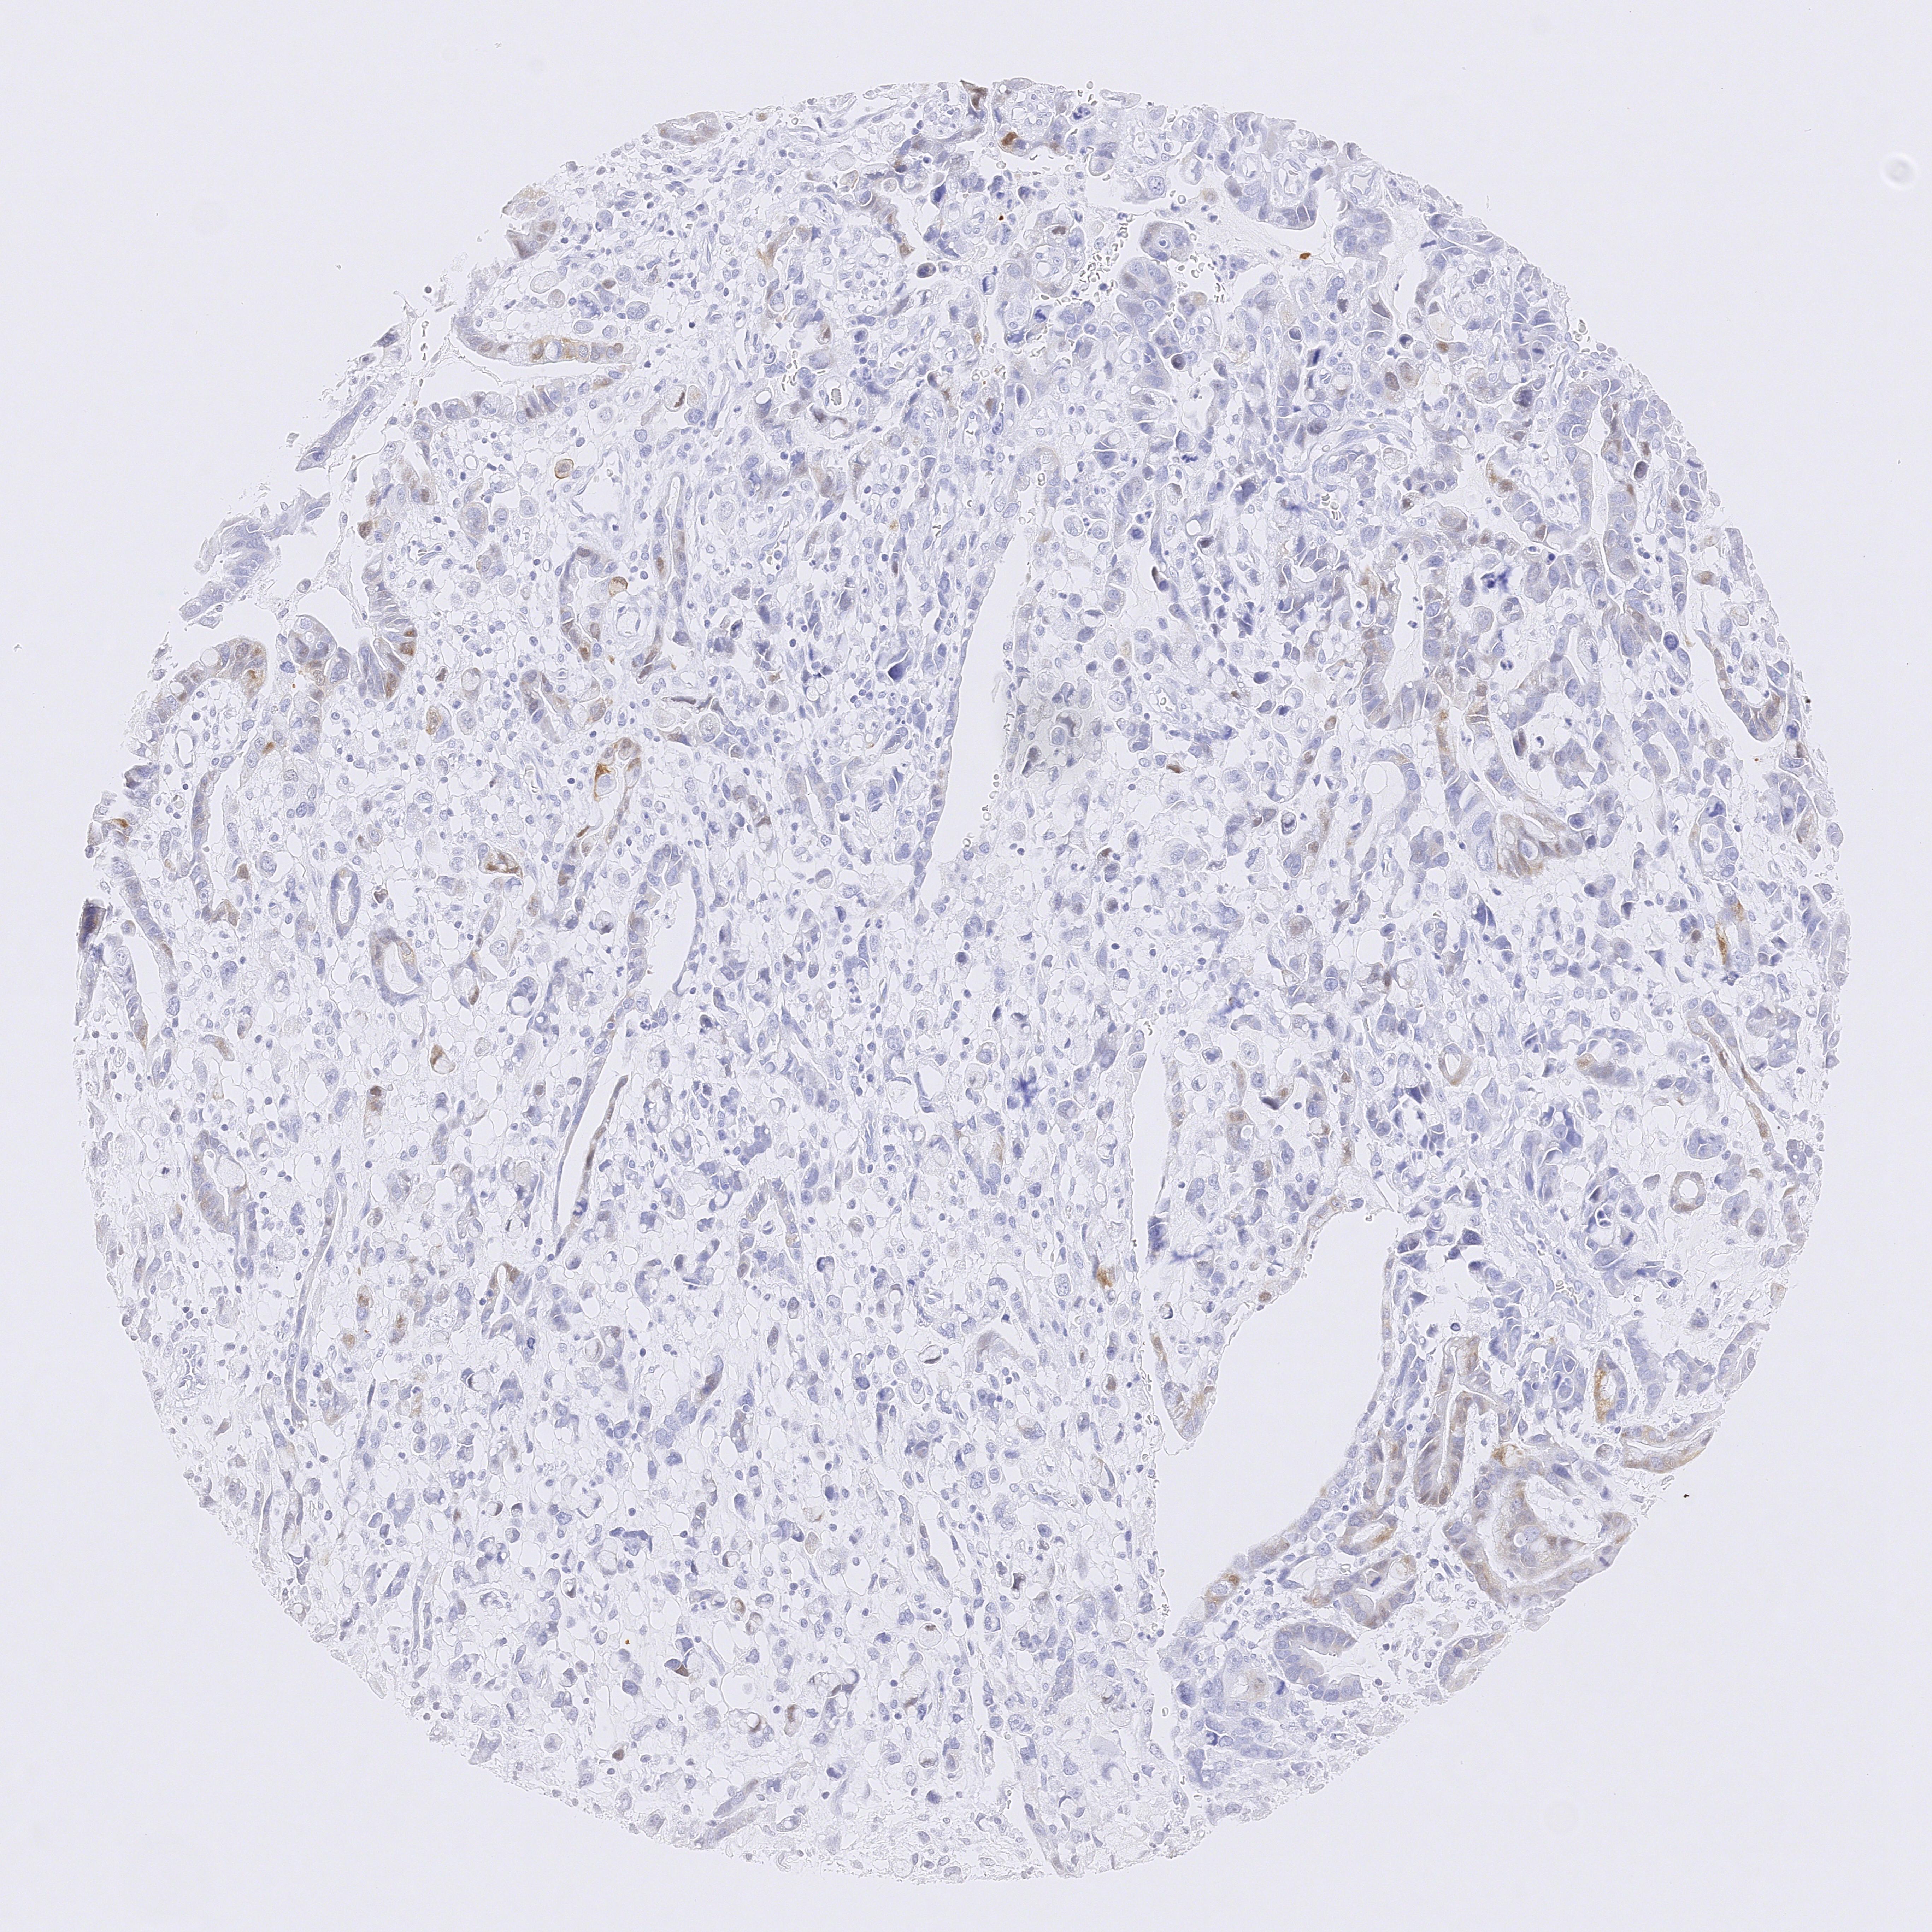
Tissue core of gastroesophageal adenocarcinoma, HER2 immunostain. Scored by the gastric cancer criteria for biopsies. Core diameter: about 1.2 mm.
IHC score: 0
Interpretation: negative